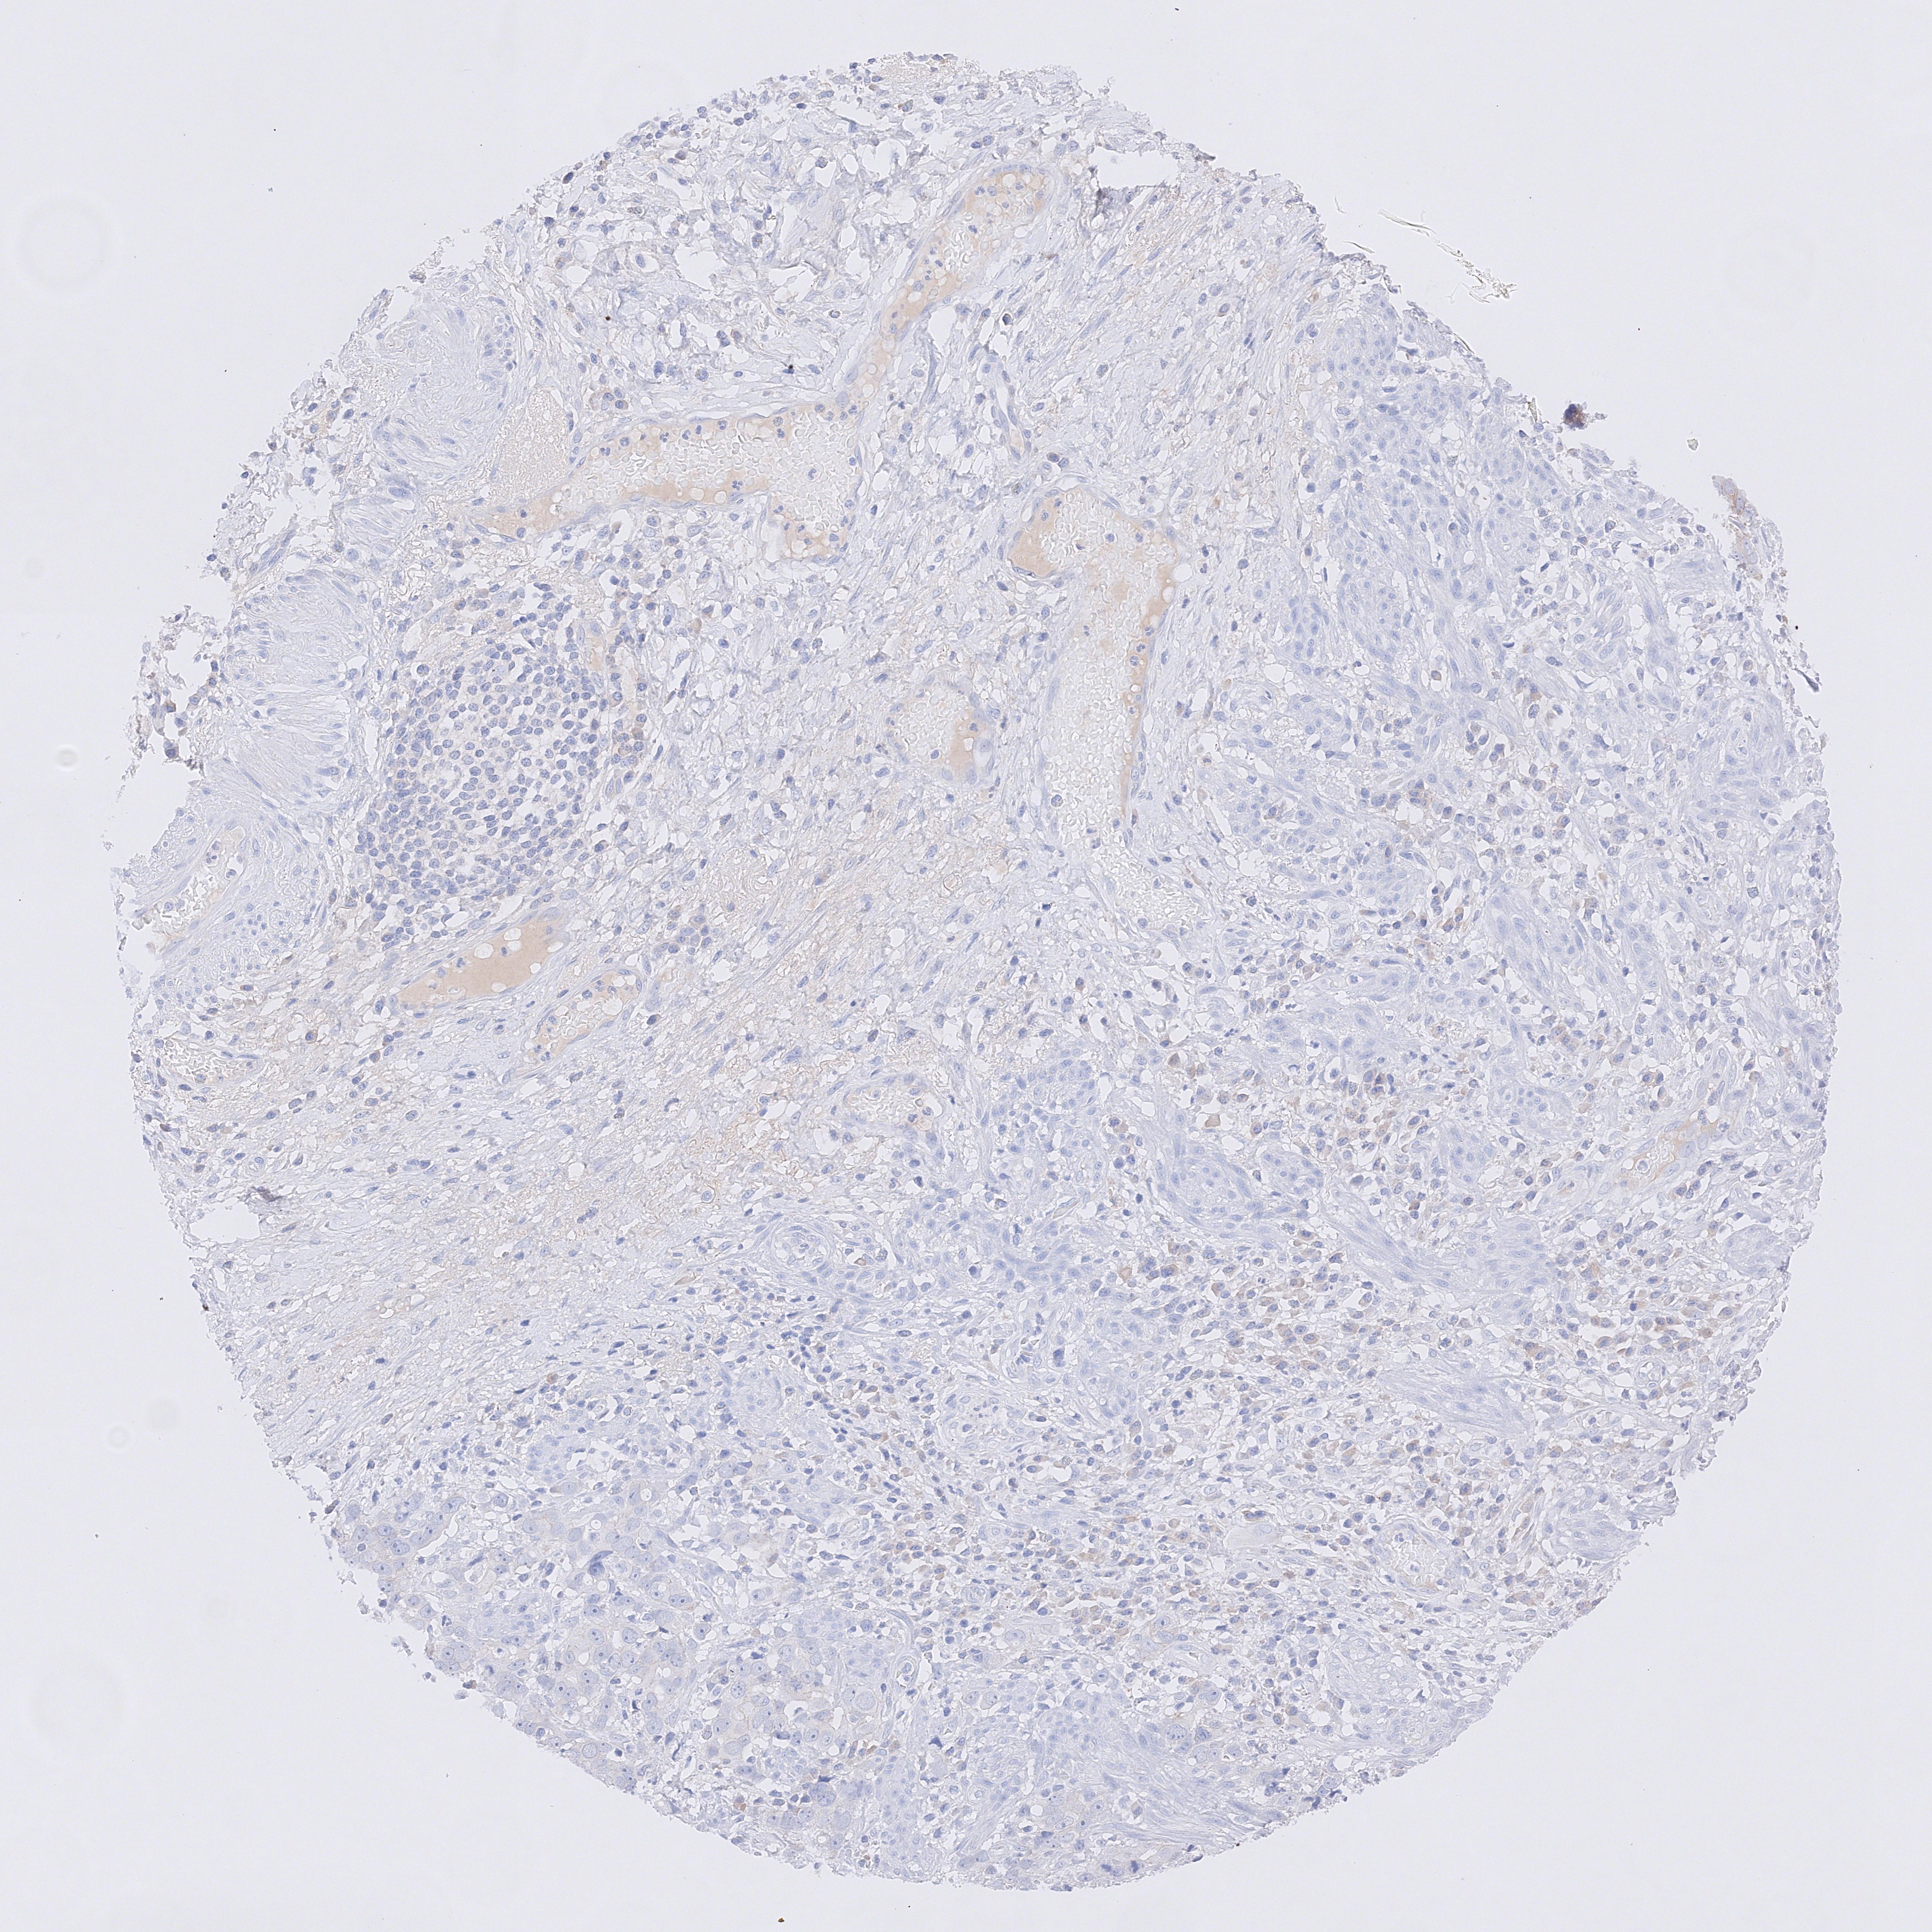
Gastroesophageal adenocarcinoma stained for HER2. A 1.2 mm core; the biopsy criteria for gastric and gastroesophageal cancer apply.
This core's HER2 status is negative.